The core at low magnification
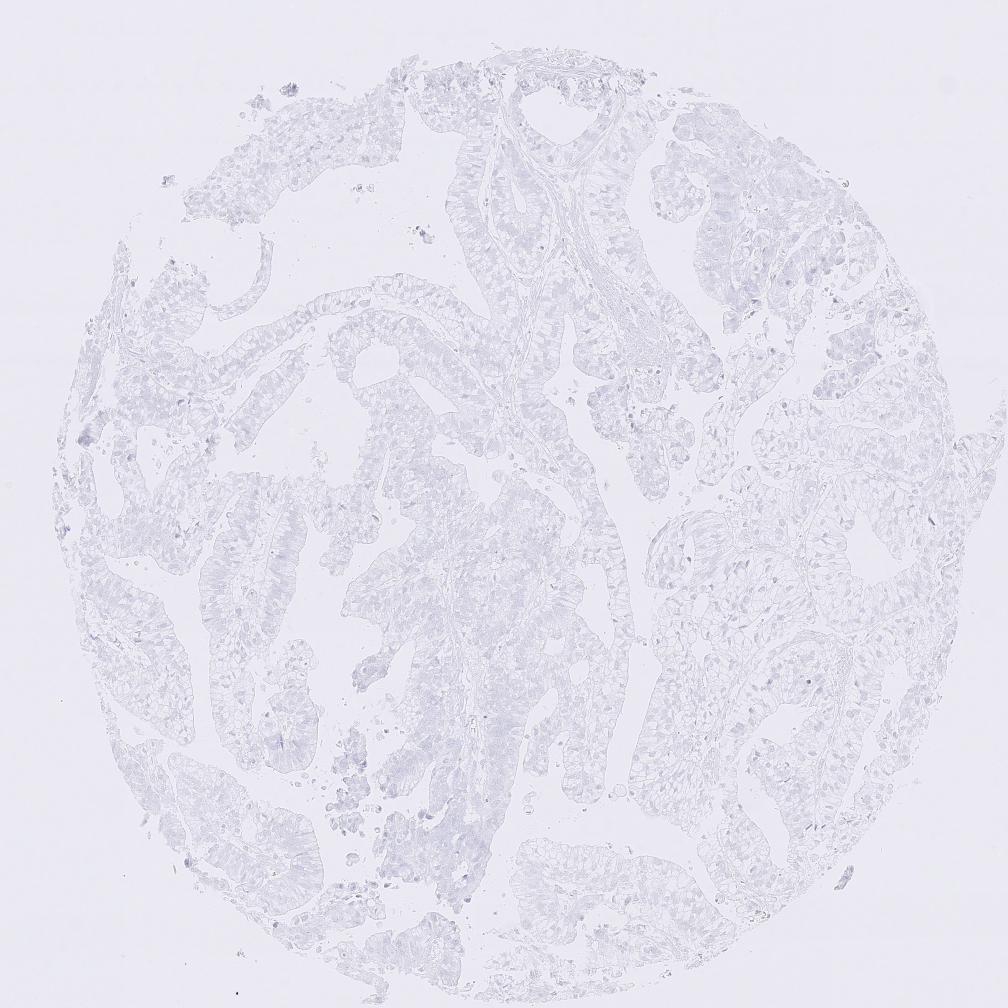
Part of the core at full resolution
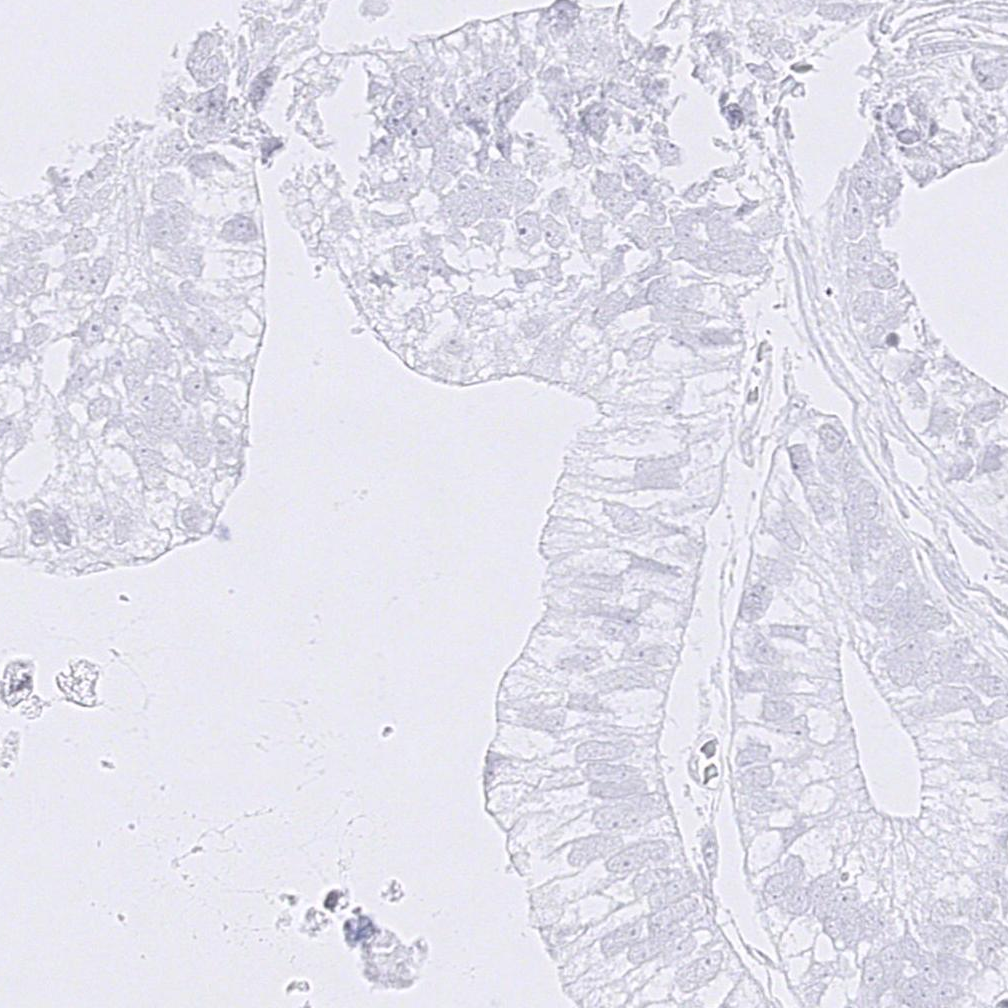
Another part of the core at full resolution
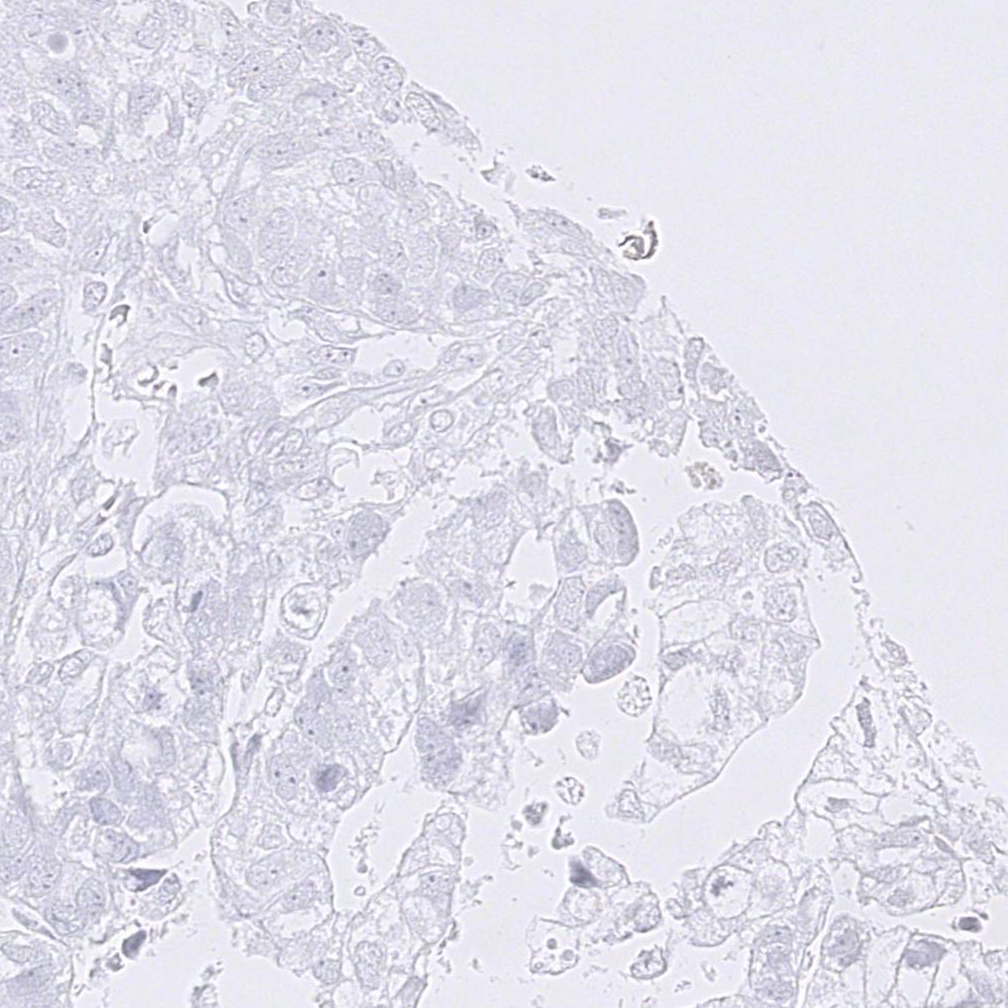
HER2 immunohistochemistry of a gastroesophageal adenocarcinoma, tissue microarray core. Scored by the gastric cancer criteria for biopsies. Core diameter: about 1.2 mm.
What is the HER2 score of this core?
HER2 IHC score 0, negative.